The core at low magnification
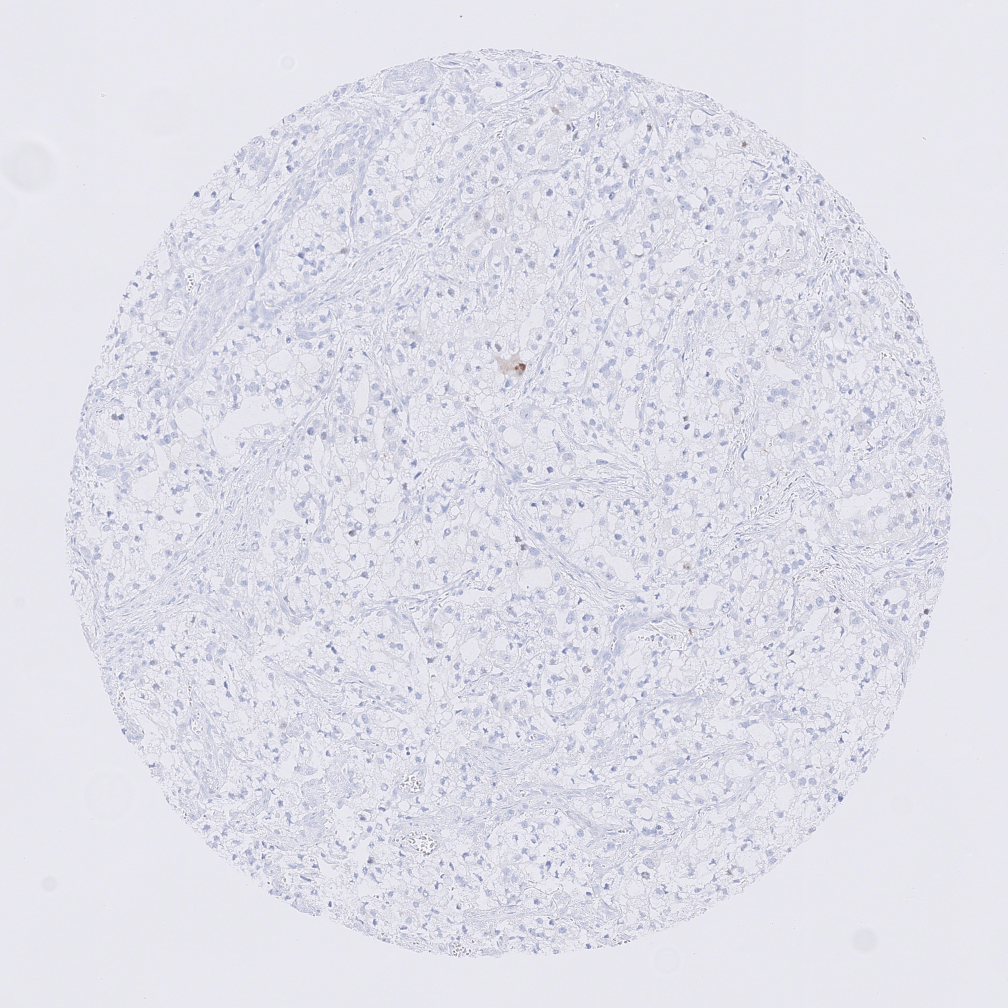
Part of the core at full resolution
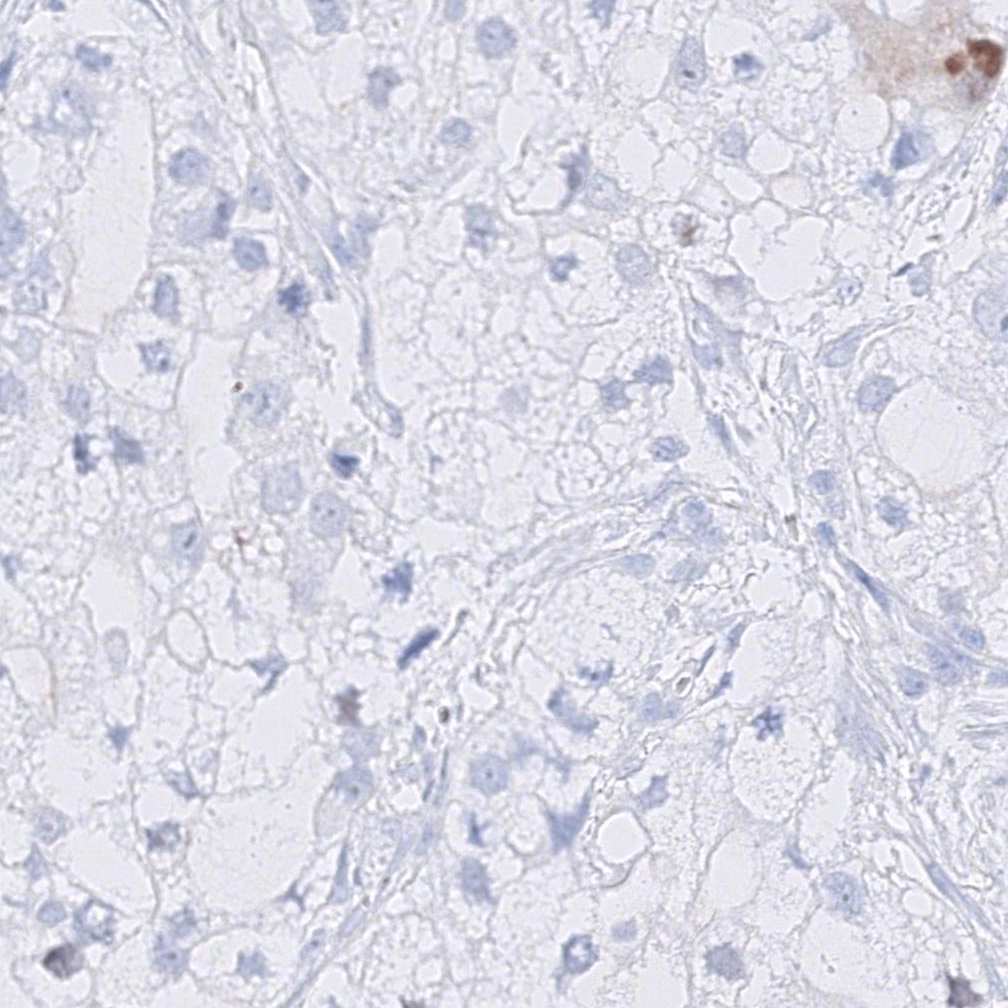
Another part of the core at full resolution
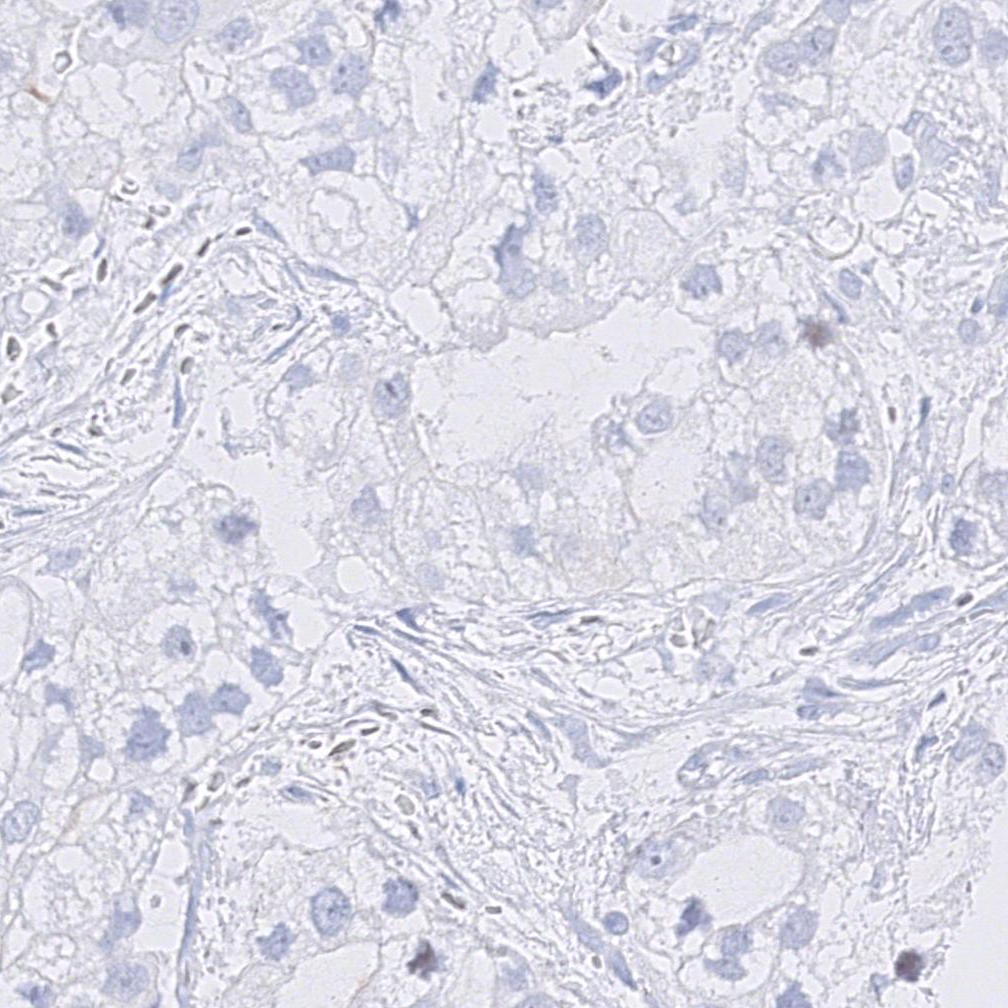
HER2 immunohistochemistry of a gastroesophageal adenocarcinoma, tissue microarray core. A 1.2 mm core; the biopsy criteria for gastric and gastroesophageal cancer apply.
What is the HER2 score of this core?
Score 0, which is negative.